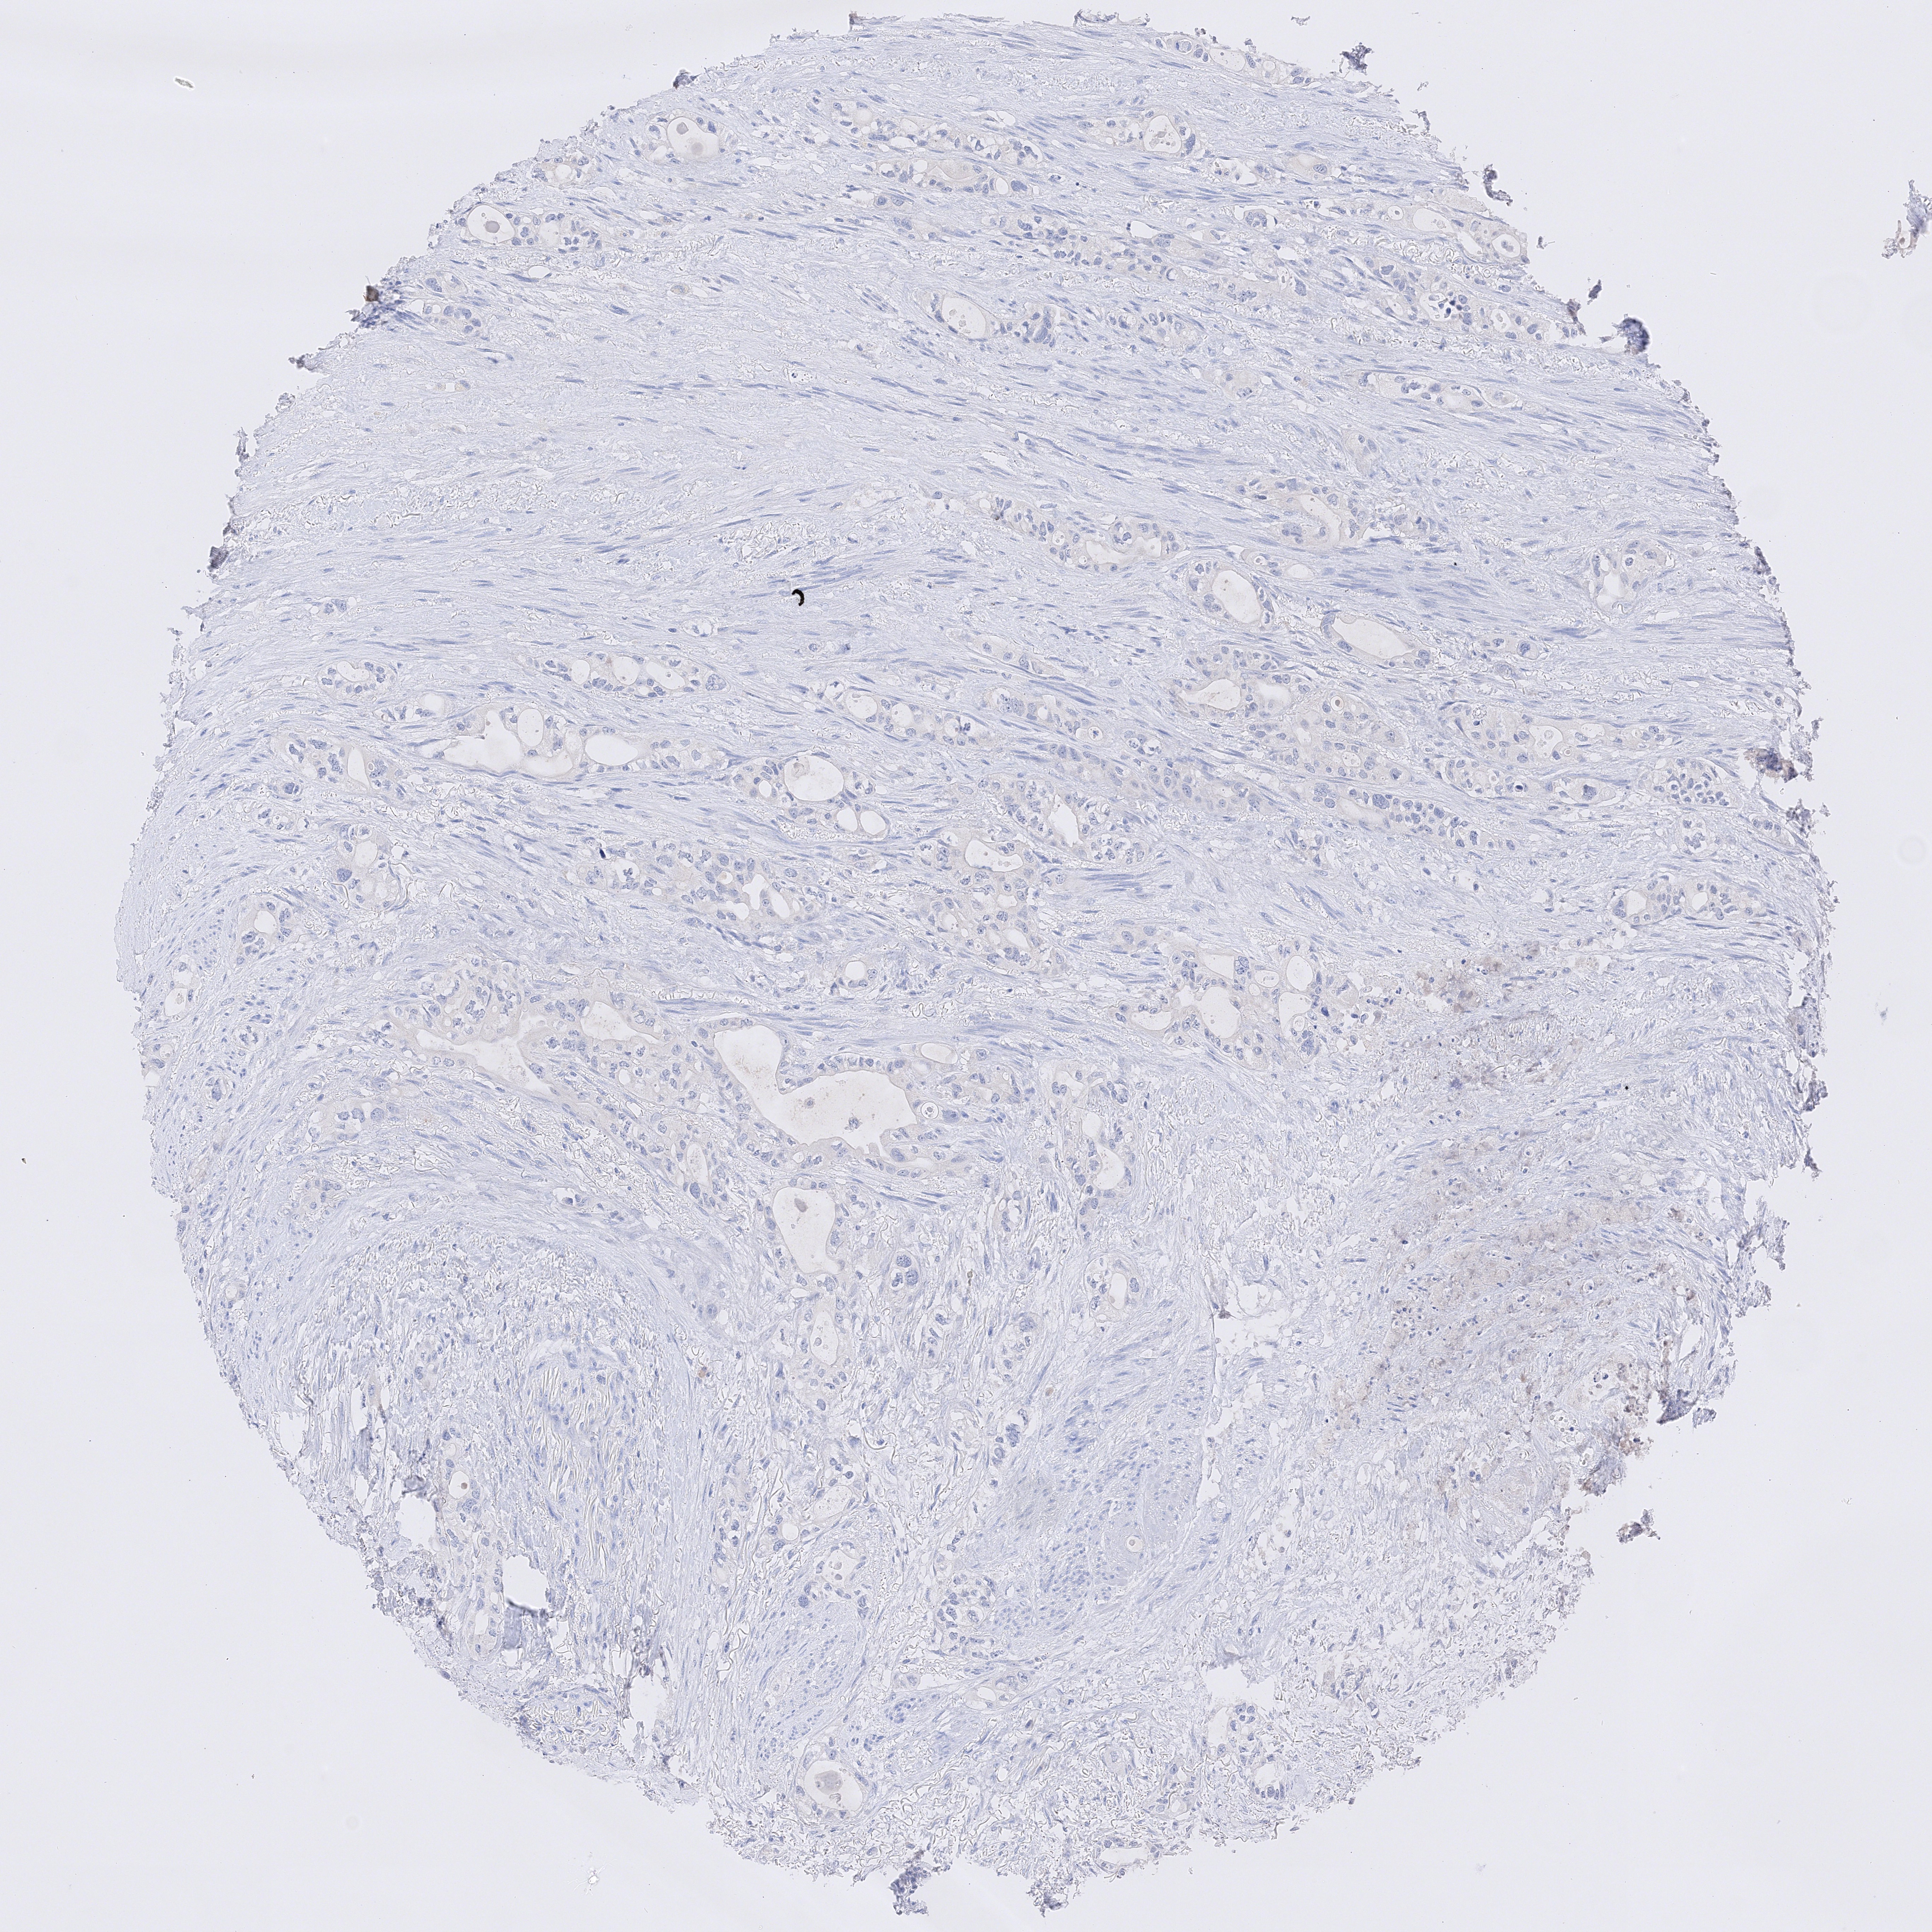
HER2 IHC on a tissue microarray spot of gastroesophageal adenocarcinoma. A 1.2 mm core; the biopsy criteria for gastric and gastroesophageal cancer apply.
HER2 status: negative.